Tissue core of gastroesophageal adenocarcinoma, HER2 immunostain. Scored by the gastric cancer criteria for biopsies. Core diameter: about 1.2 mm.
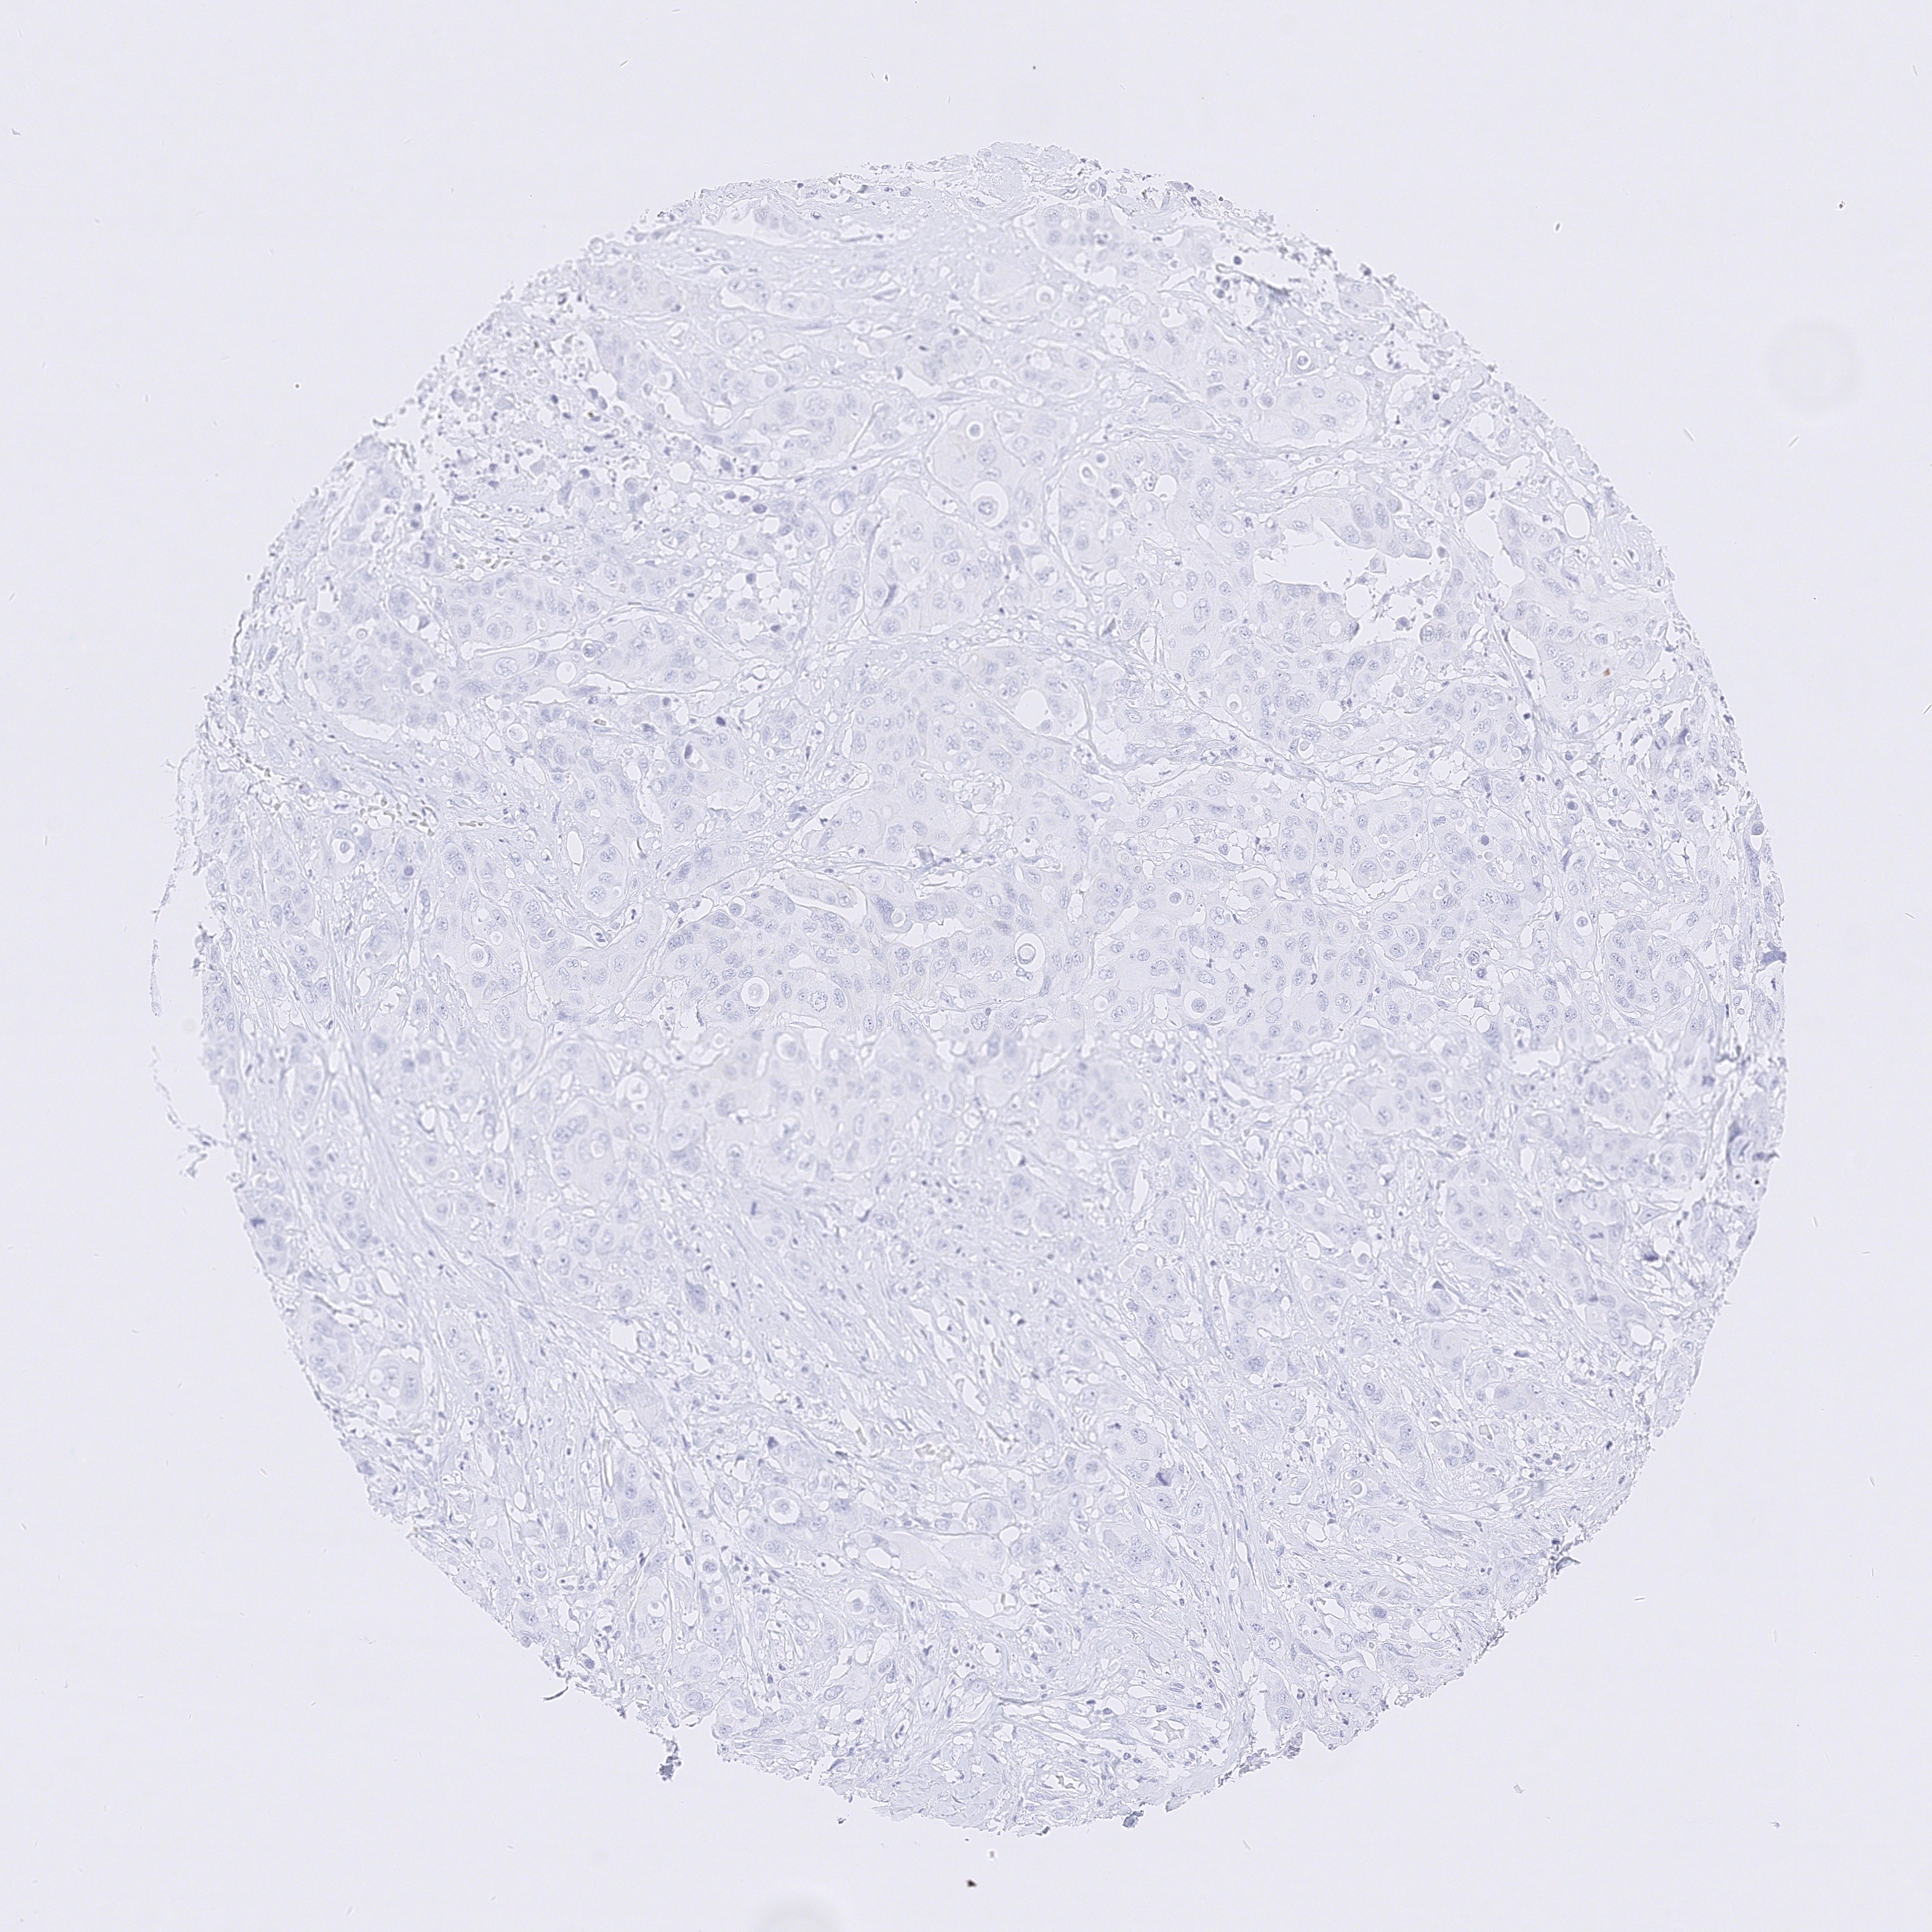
Negative for HER2 by immunohistochemistry (score 0).